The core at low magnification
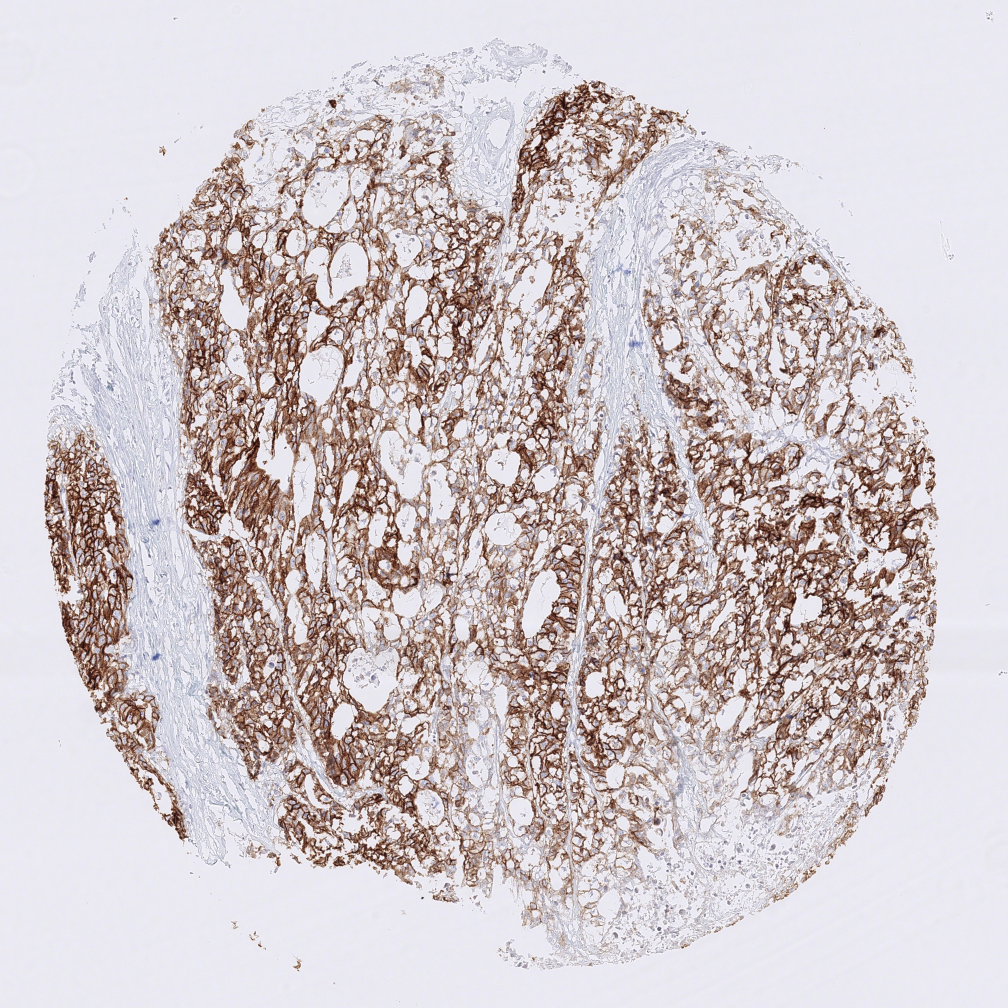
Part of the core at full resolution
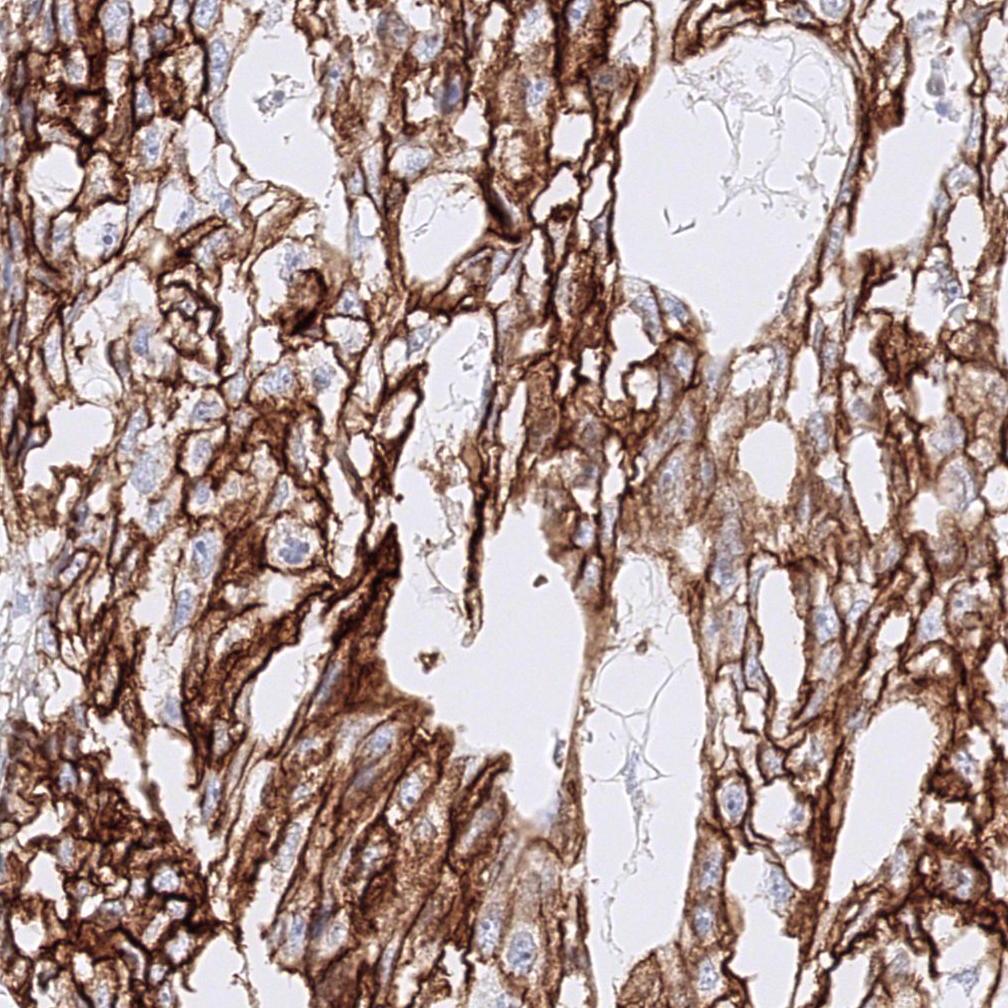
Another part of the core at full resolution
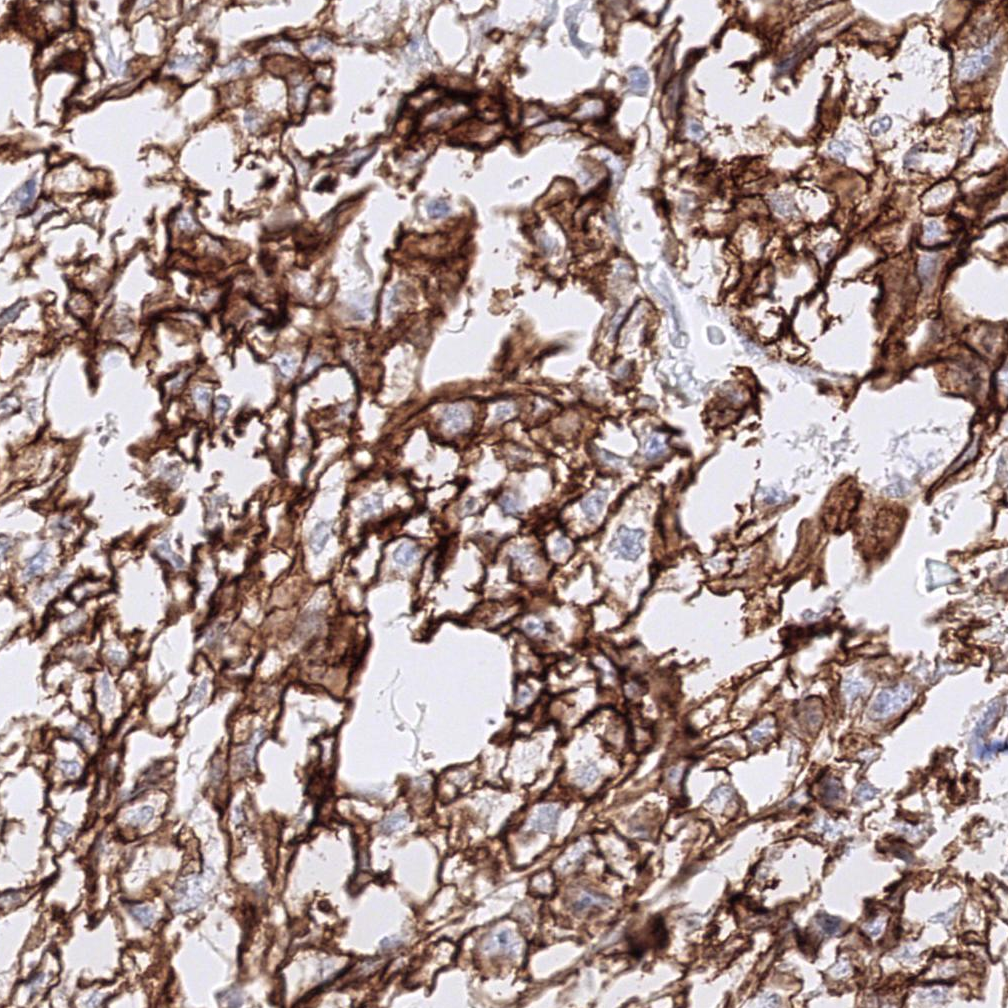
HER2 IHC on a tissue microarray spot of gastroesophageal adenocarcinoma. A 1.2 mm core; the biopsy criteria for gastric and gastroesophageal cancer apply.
HER2 score 3+, defined as a cluster of 5 or more tumor cells with strong membrane staining, complete, basolateral or lateral. The result is positive.